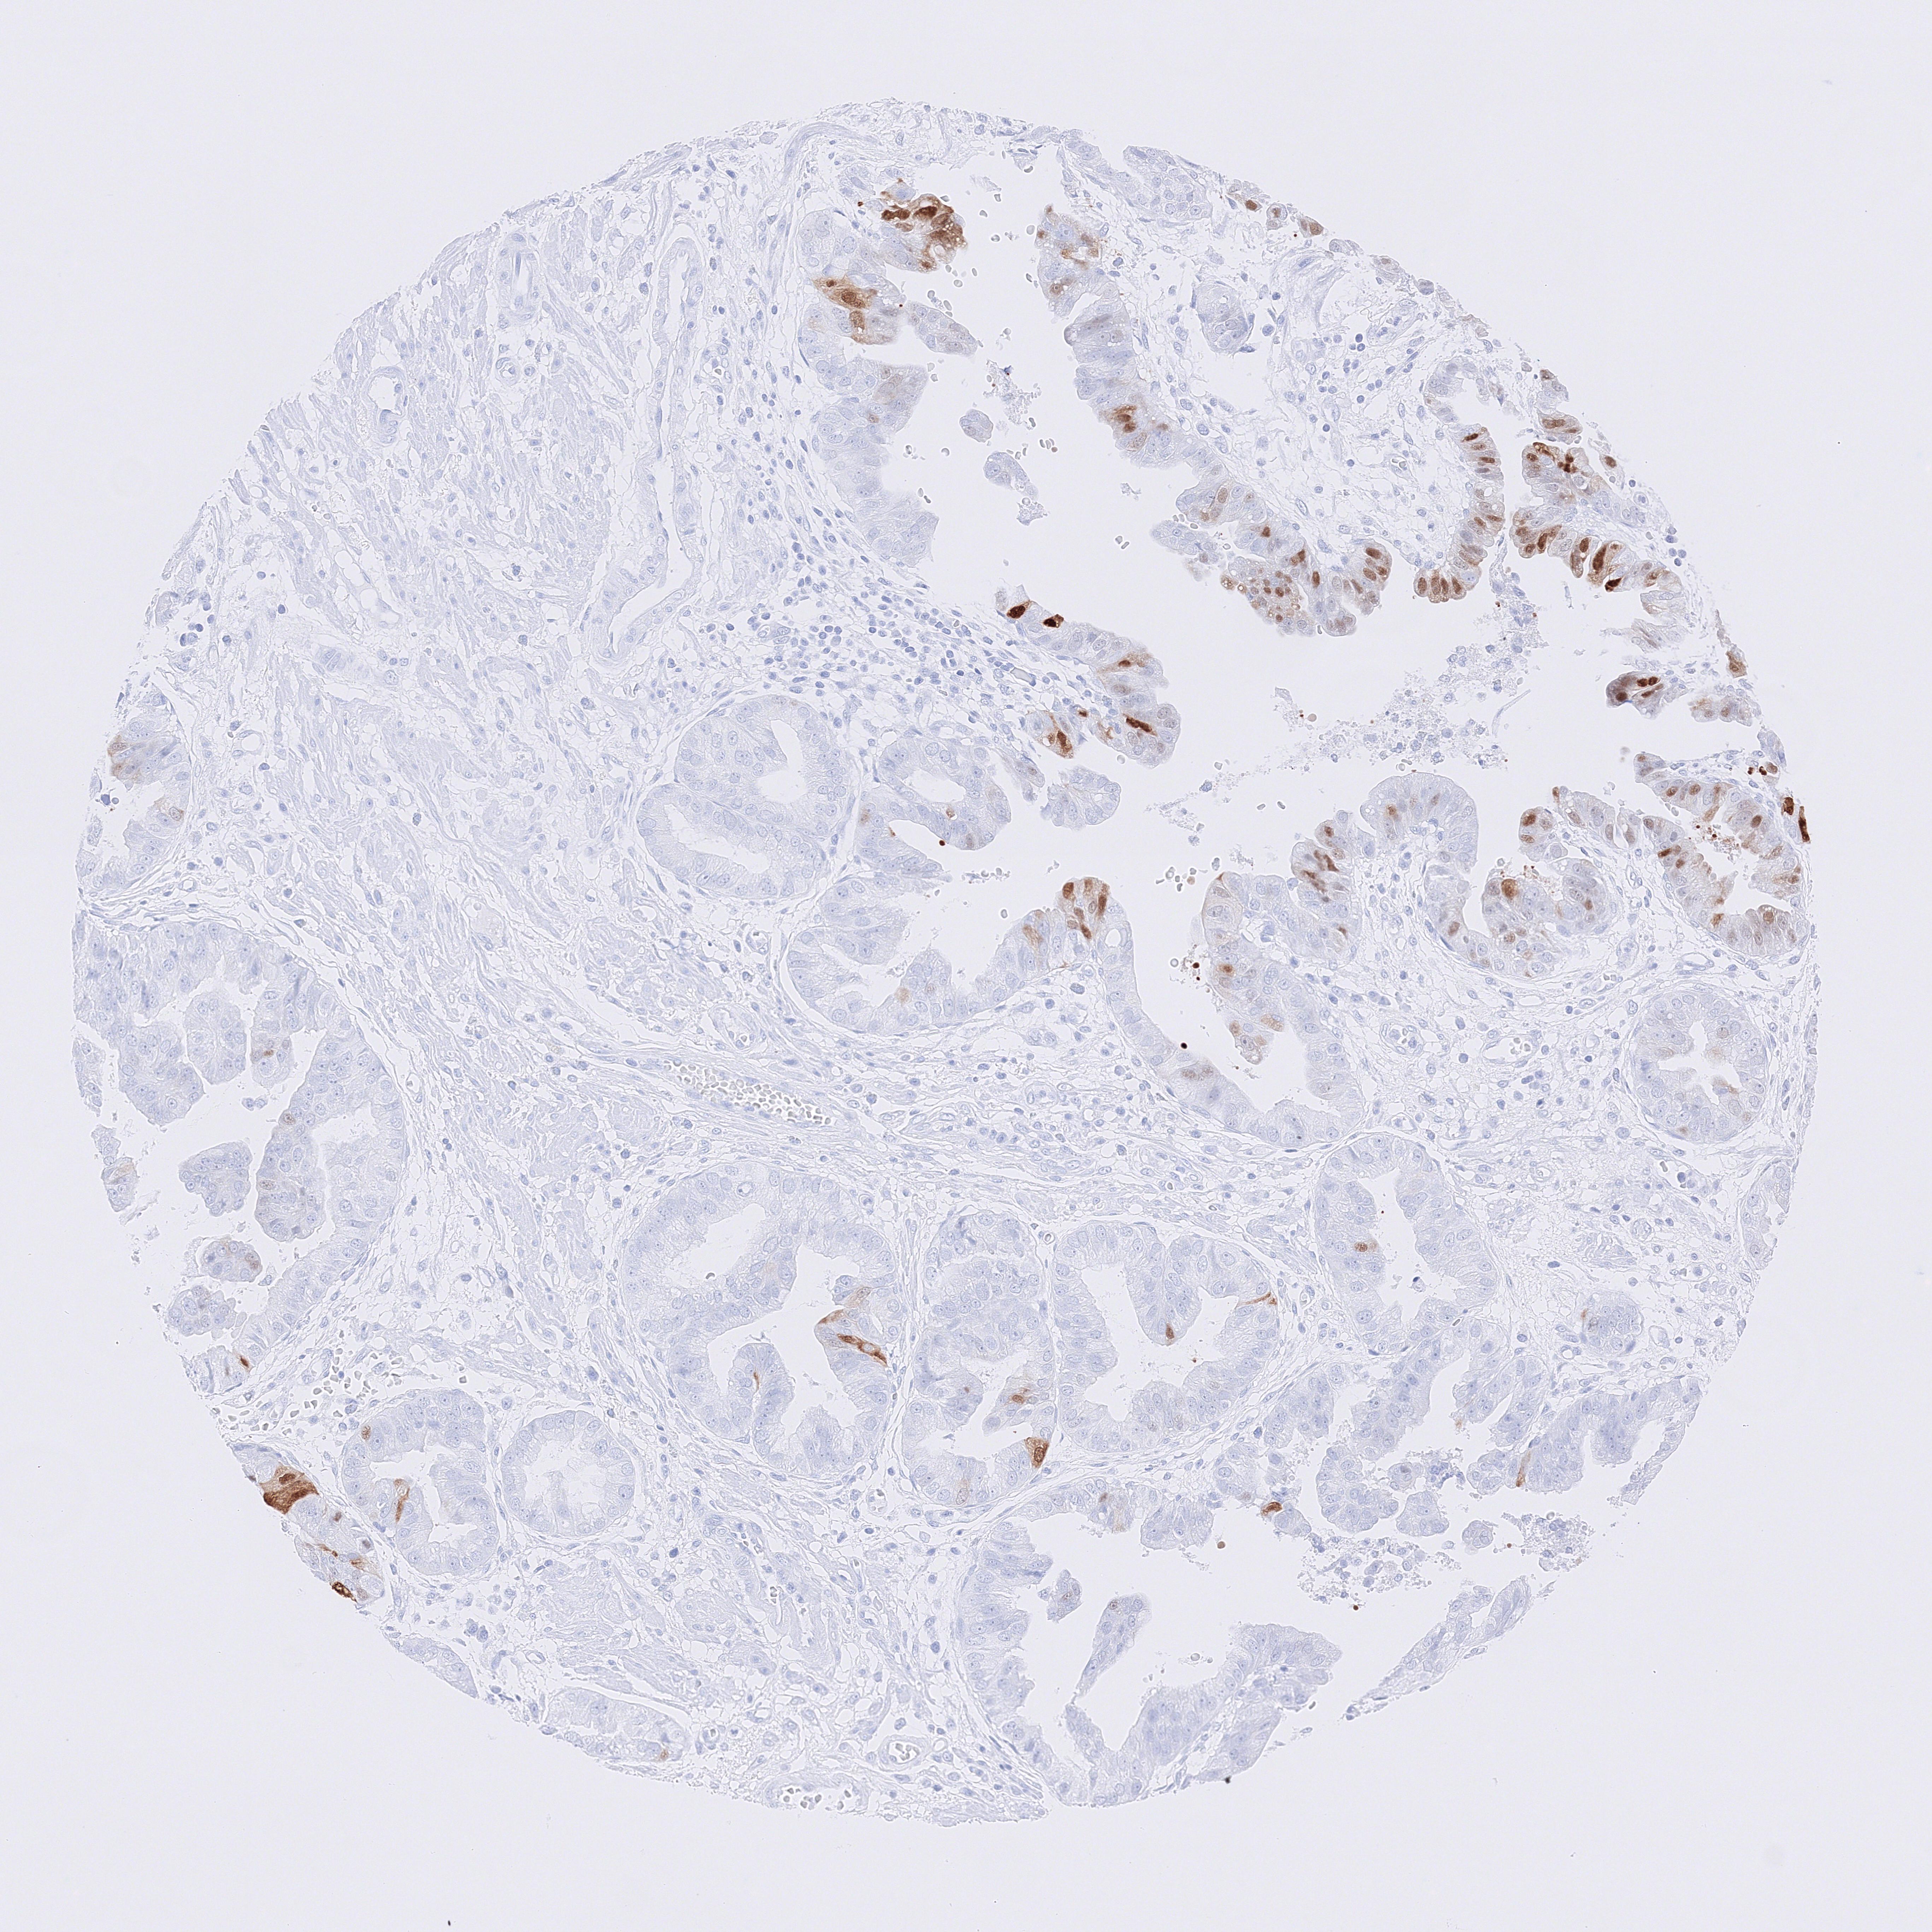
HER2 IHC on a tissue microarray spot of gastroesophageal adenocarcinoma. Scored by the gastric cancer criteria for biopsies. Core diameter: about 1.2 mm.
HER2 score: 0
Interpretation: negative